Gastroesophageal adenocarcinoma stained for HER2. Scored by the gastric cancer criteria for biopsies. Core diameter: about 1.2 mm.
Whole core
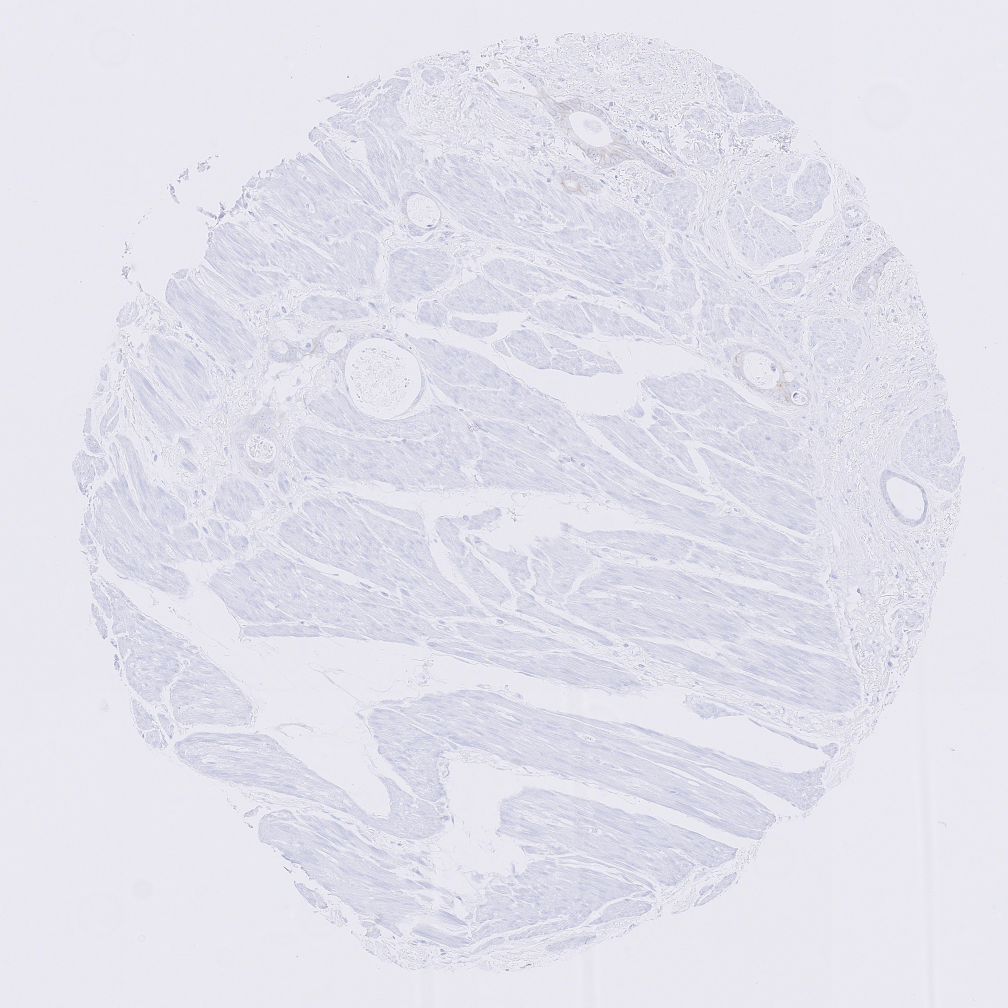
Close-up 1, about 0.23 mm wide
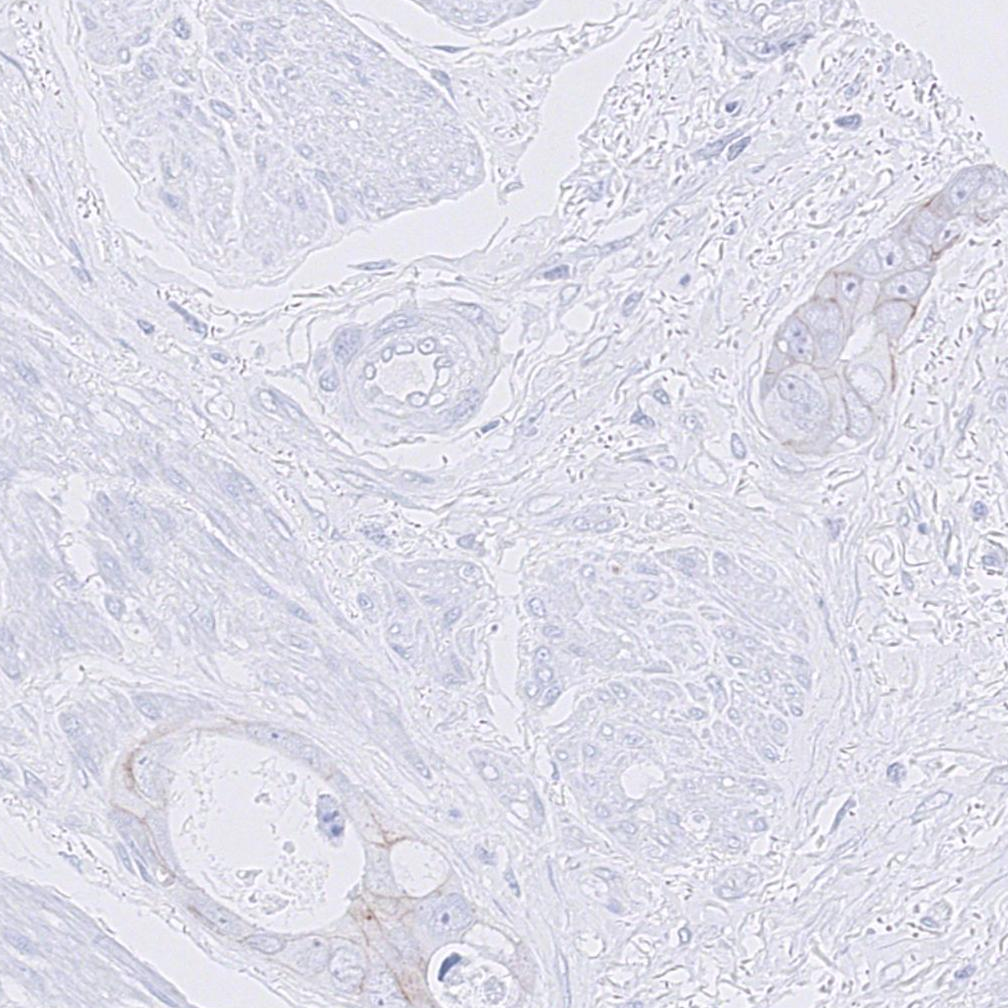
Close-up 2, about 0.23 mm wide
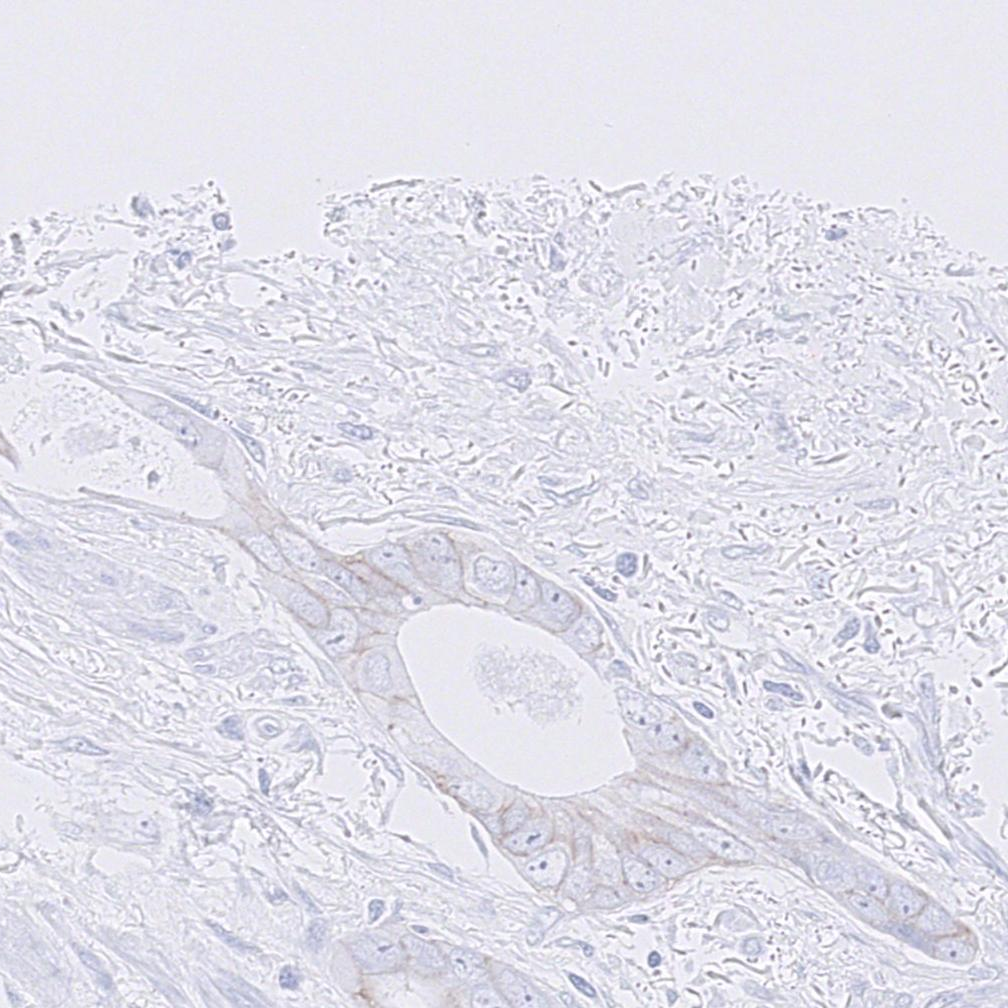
HER2 IHC score 2+, equivocal.
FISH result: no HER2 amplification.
The final HER2 status is negative.